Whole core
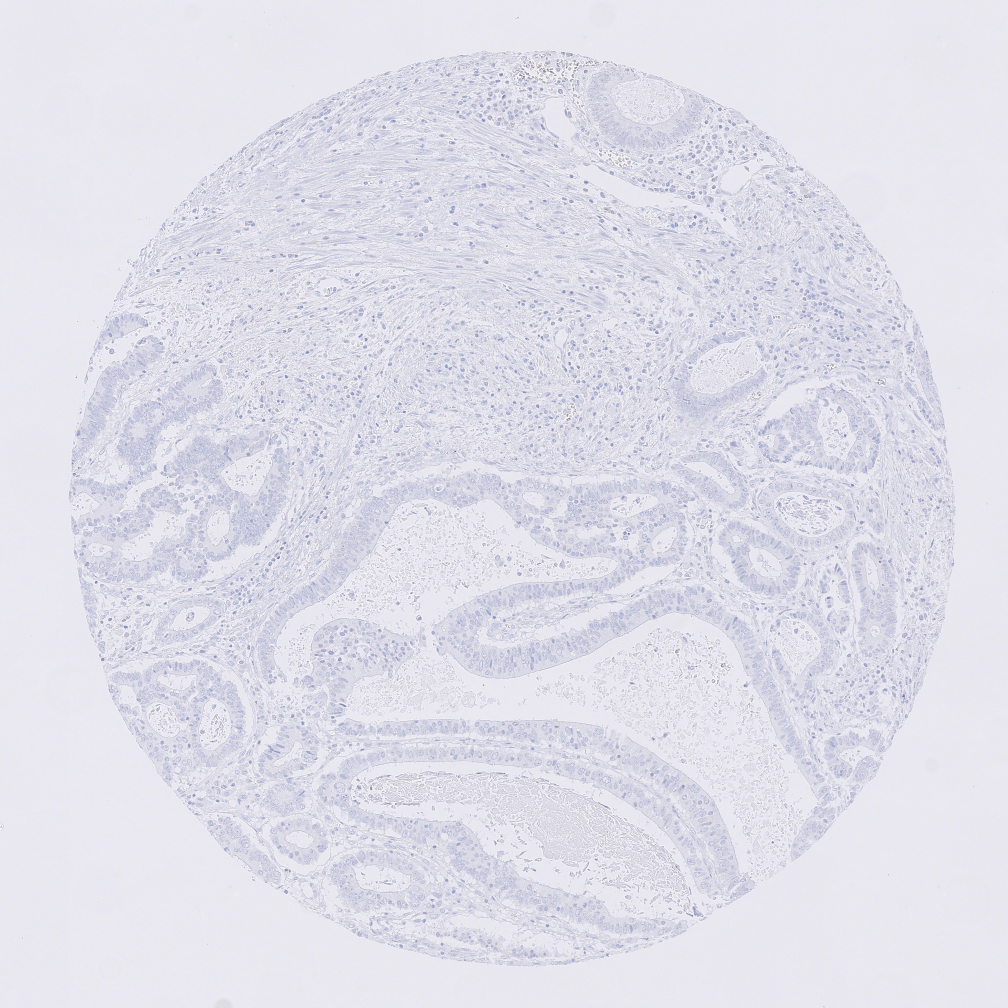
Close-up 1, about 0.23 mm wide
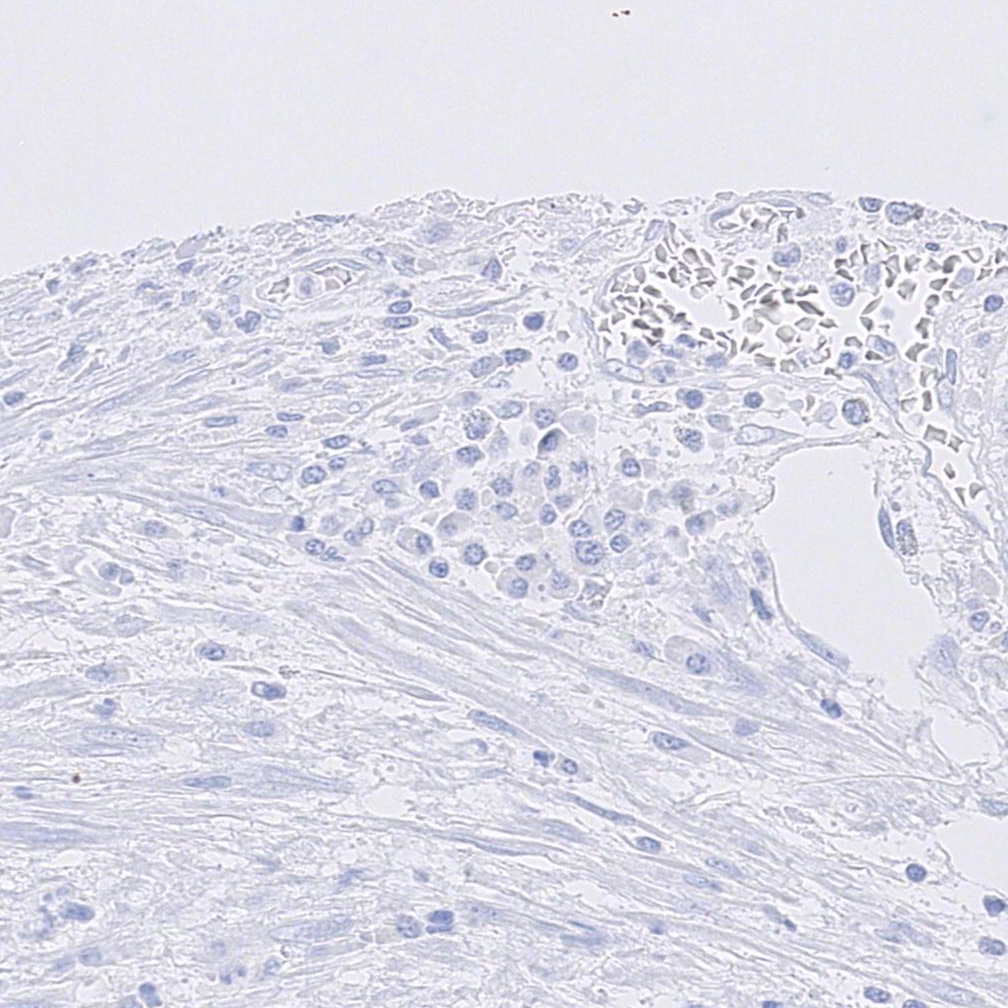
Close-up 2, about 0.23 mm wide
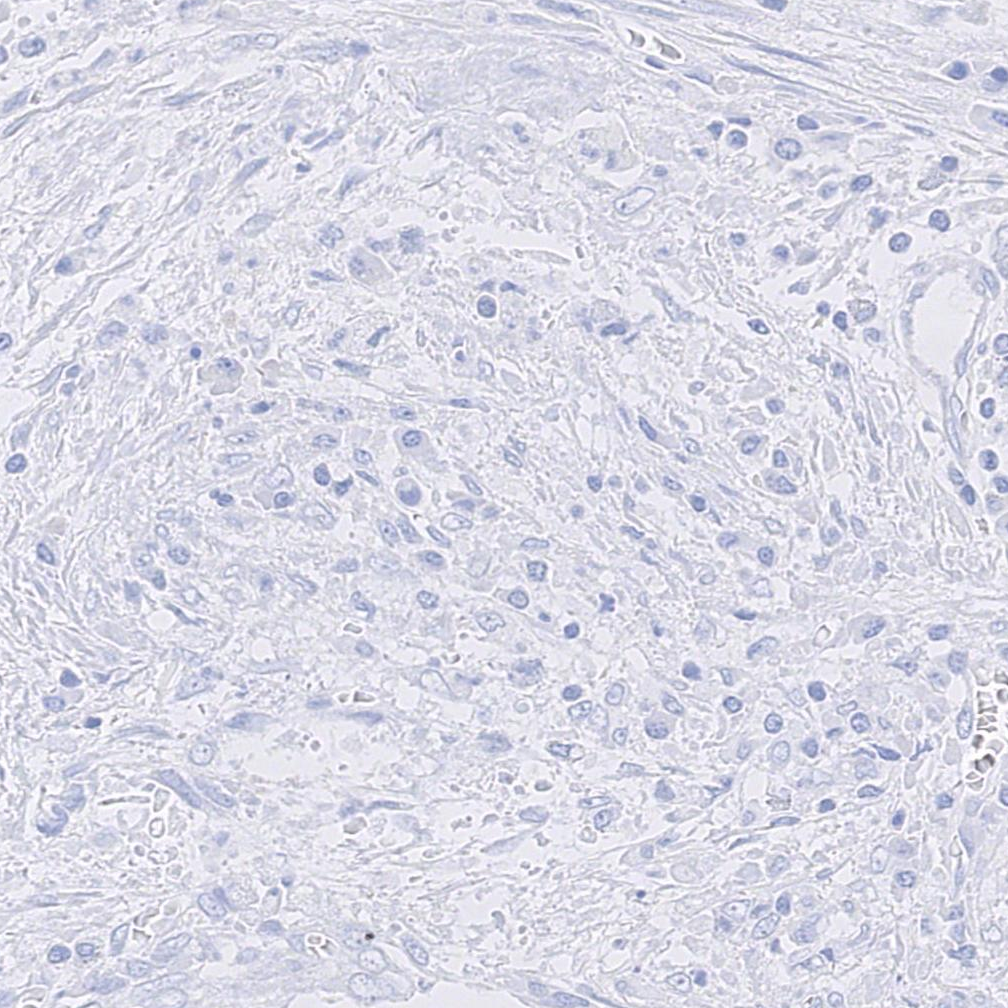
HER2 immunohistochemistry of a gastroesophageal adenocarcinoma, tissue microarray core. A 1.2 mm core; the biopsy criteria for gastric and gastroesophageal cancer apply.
Score 0, which is negative.